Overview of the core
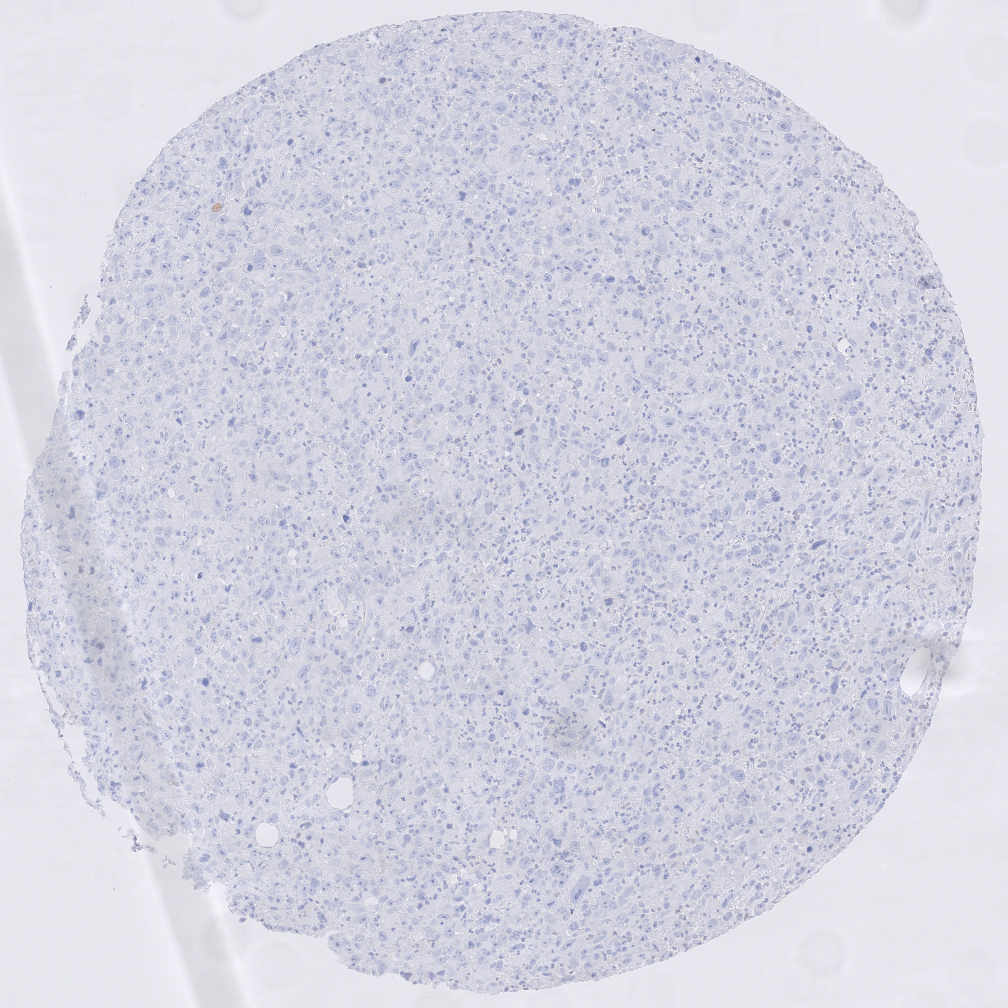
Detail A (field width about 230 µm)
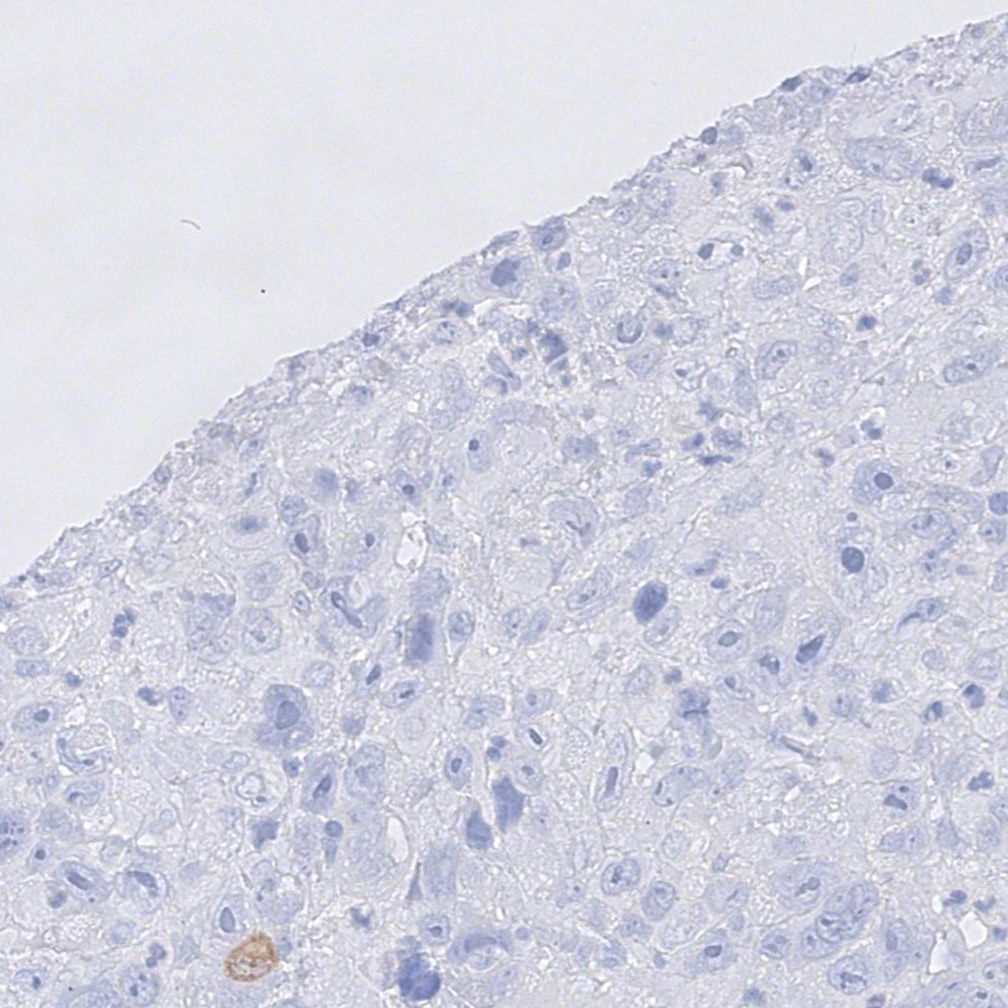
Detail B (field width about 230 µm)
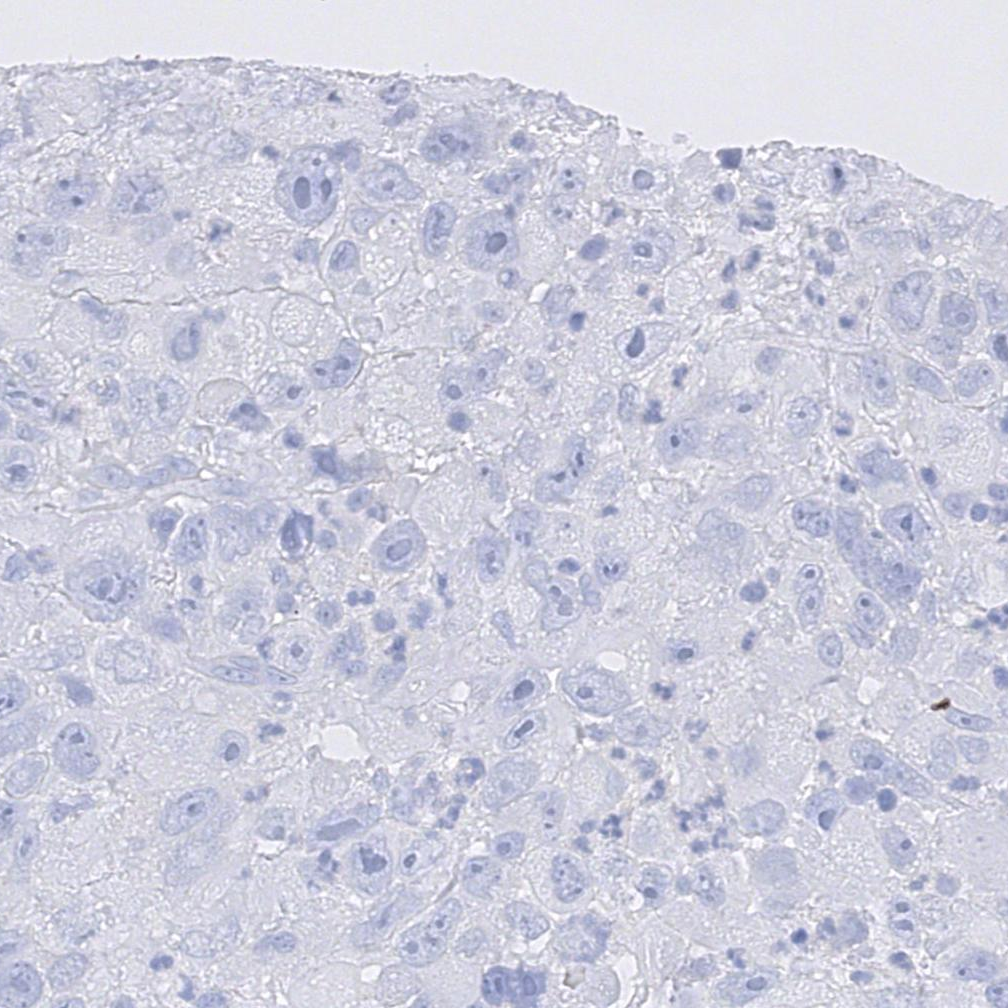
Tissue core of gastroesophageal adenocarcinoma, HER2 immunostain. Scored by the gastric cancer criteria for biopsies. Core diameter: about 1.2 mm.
This core's HER2 status is negative.